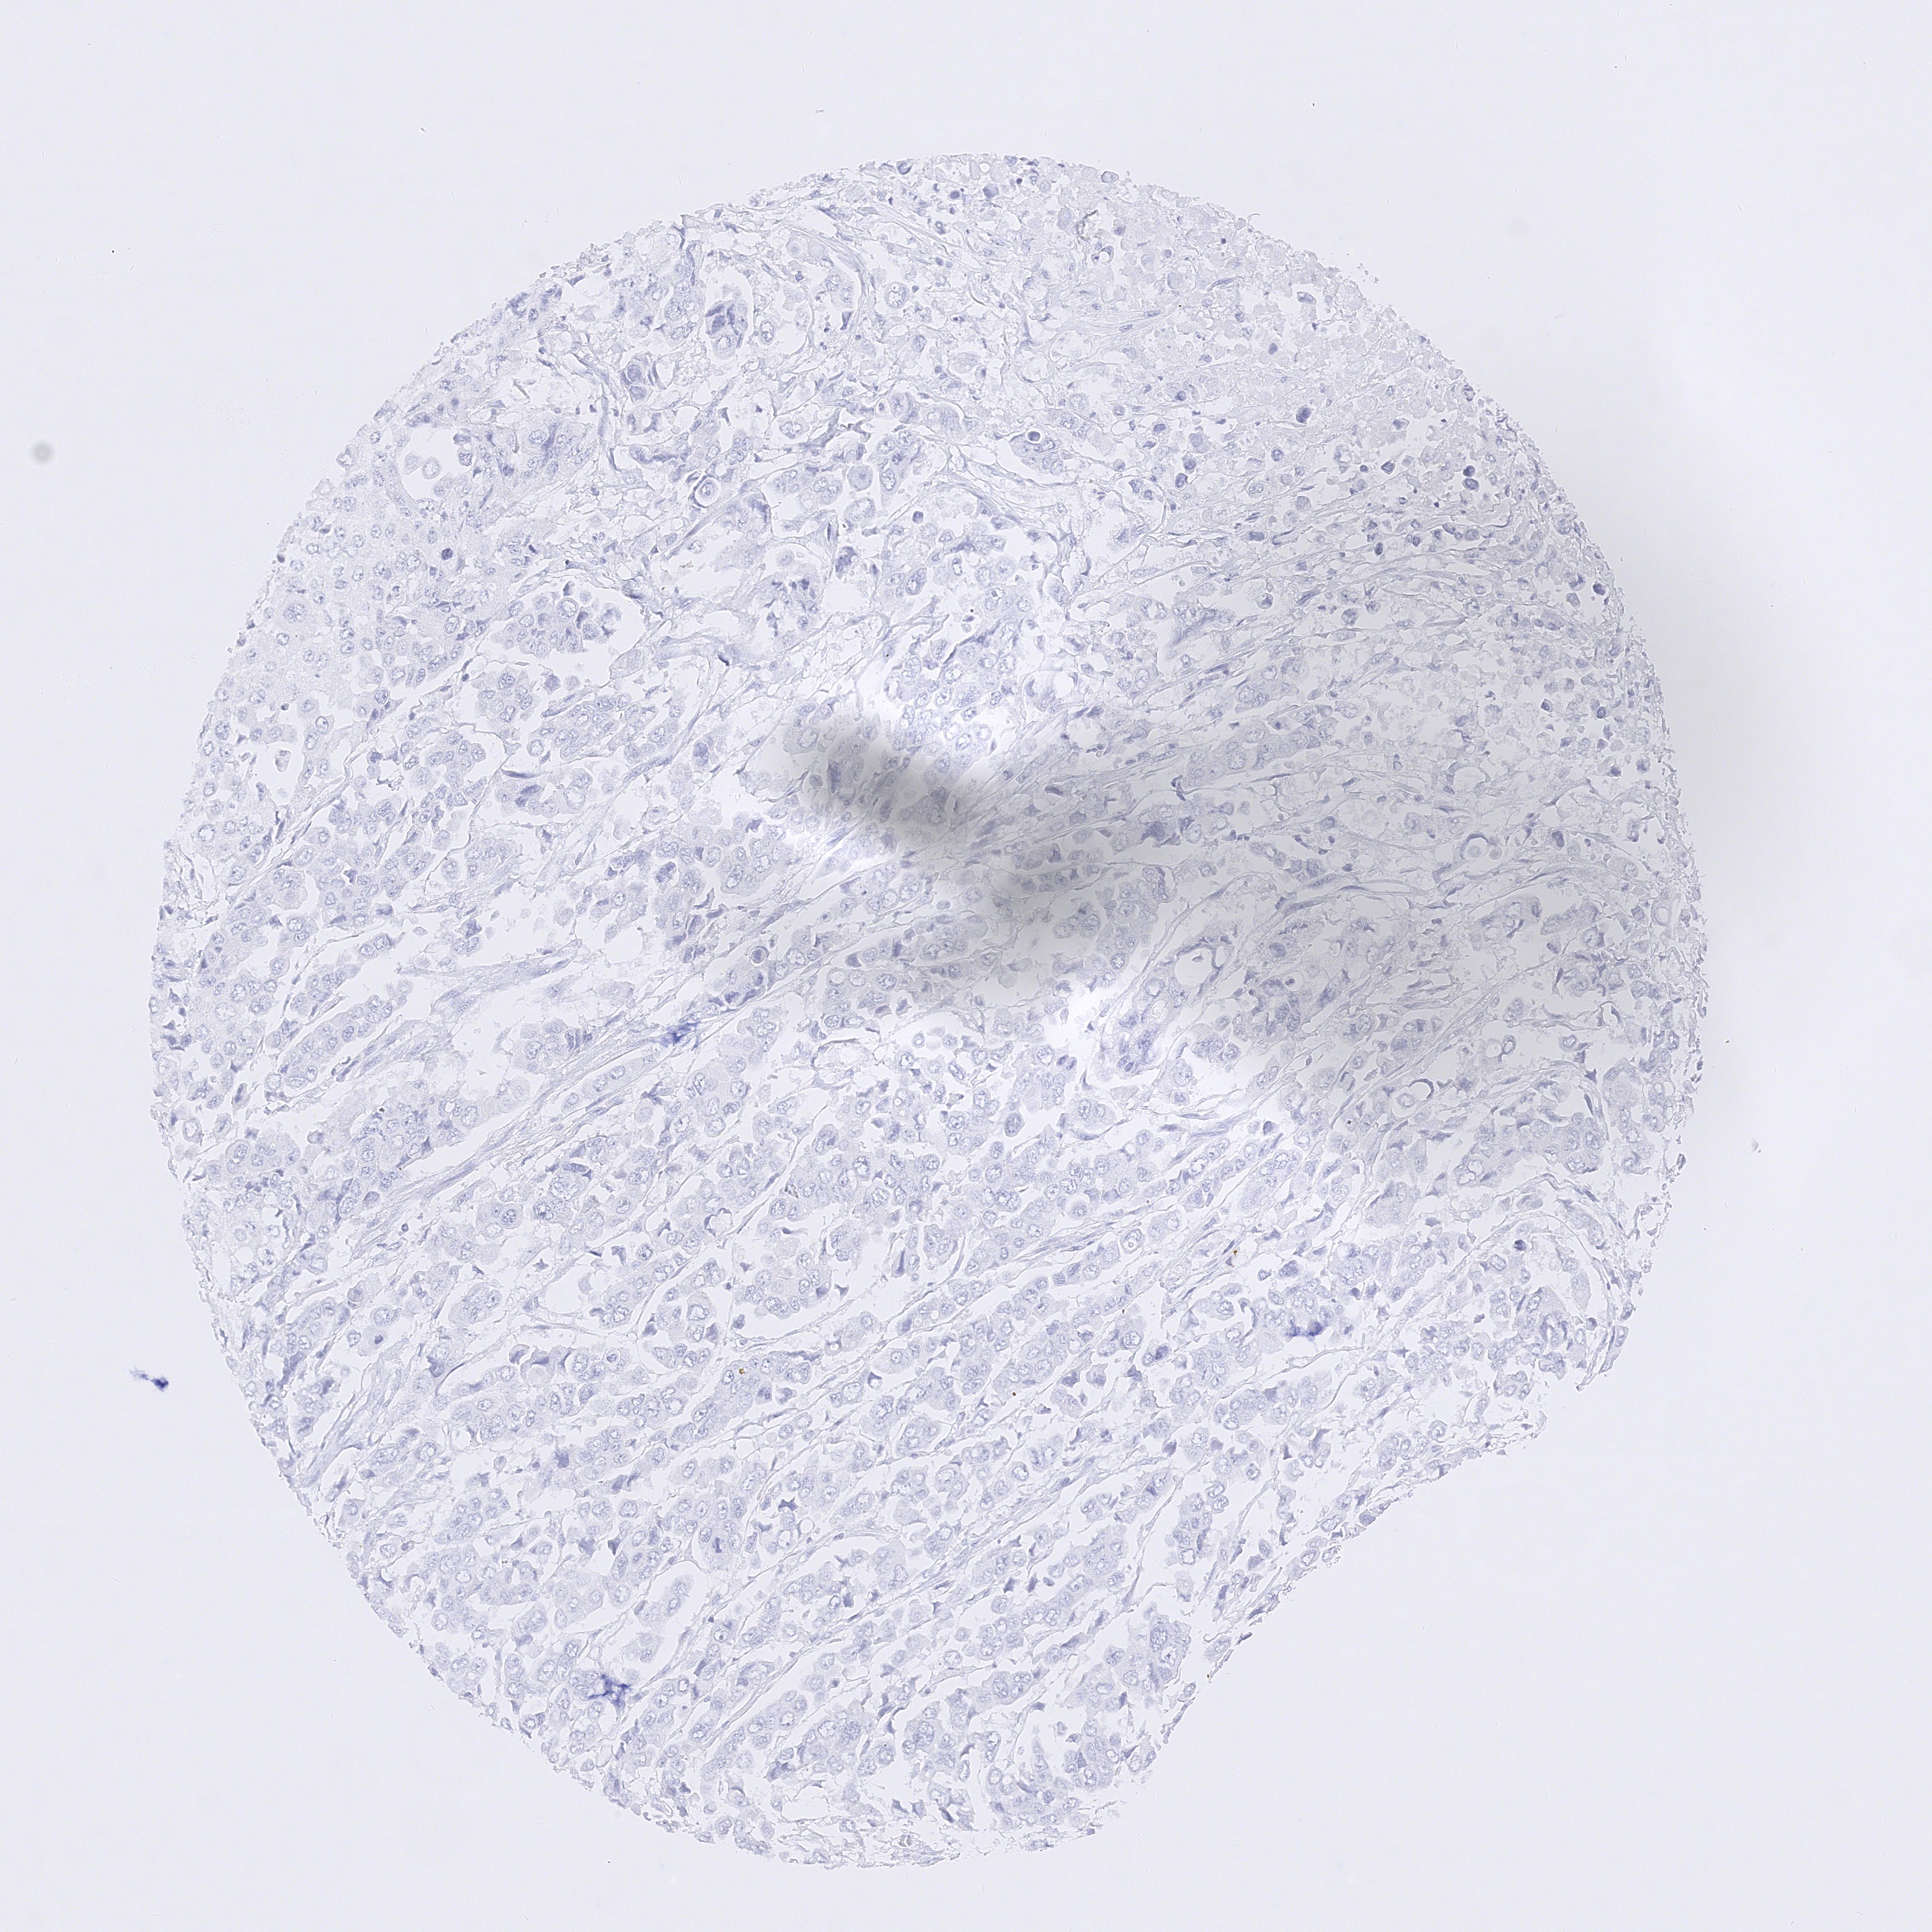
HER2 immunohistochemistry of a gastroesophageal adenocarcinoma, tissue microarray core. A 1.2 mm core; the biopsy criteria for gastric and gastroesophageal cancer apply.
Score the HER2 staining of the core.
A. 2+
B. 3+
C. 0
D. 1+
C. 0